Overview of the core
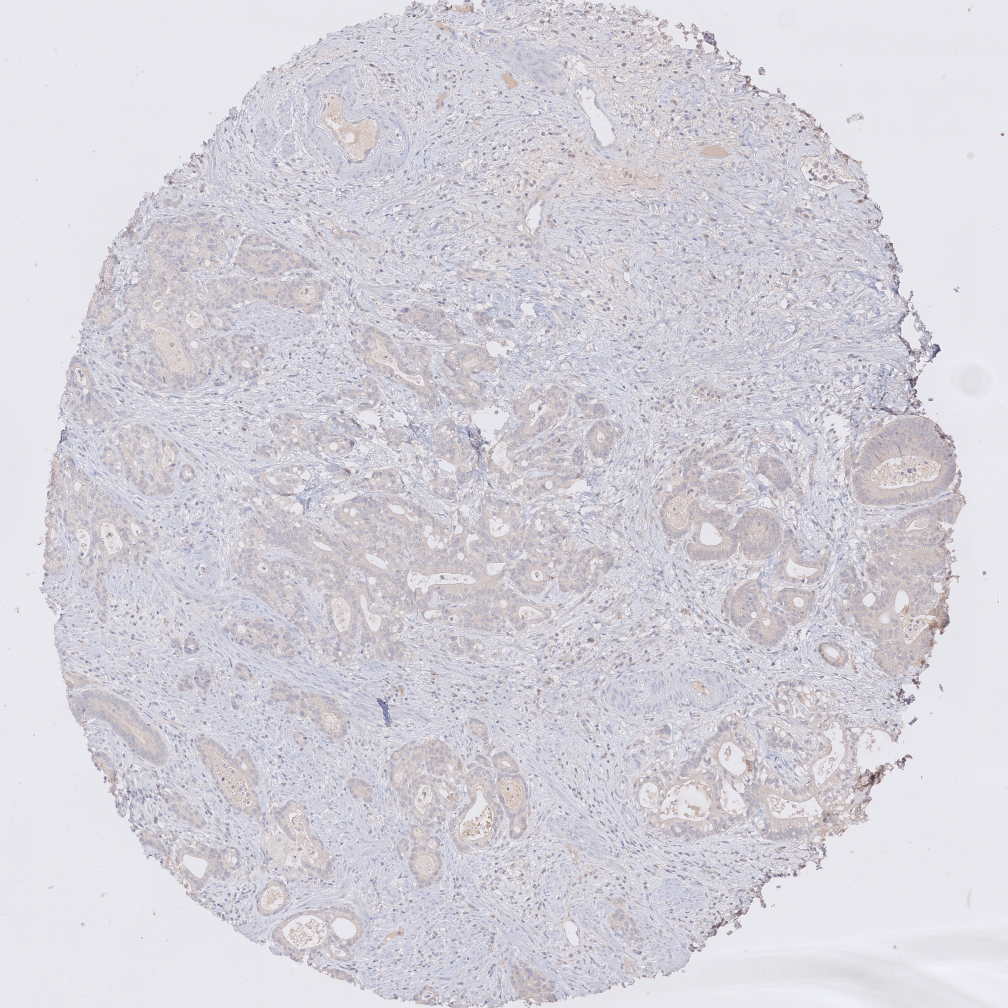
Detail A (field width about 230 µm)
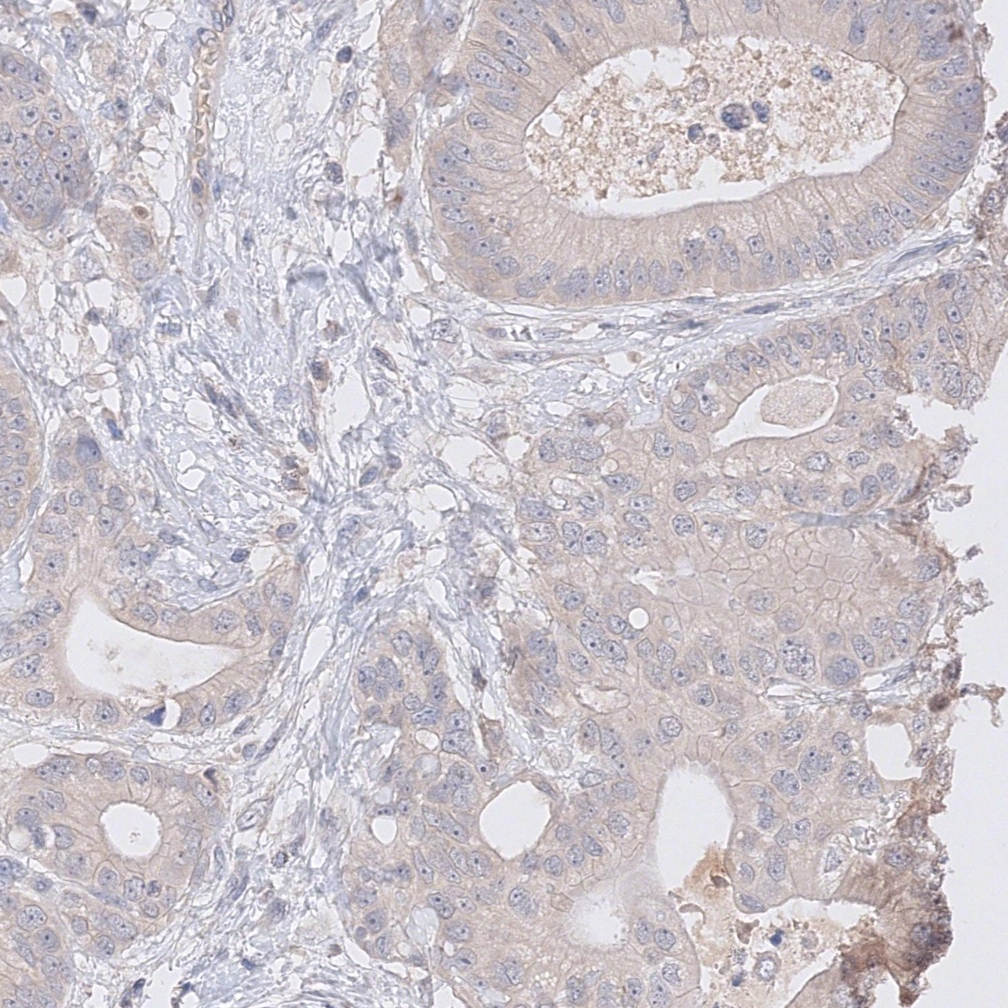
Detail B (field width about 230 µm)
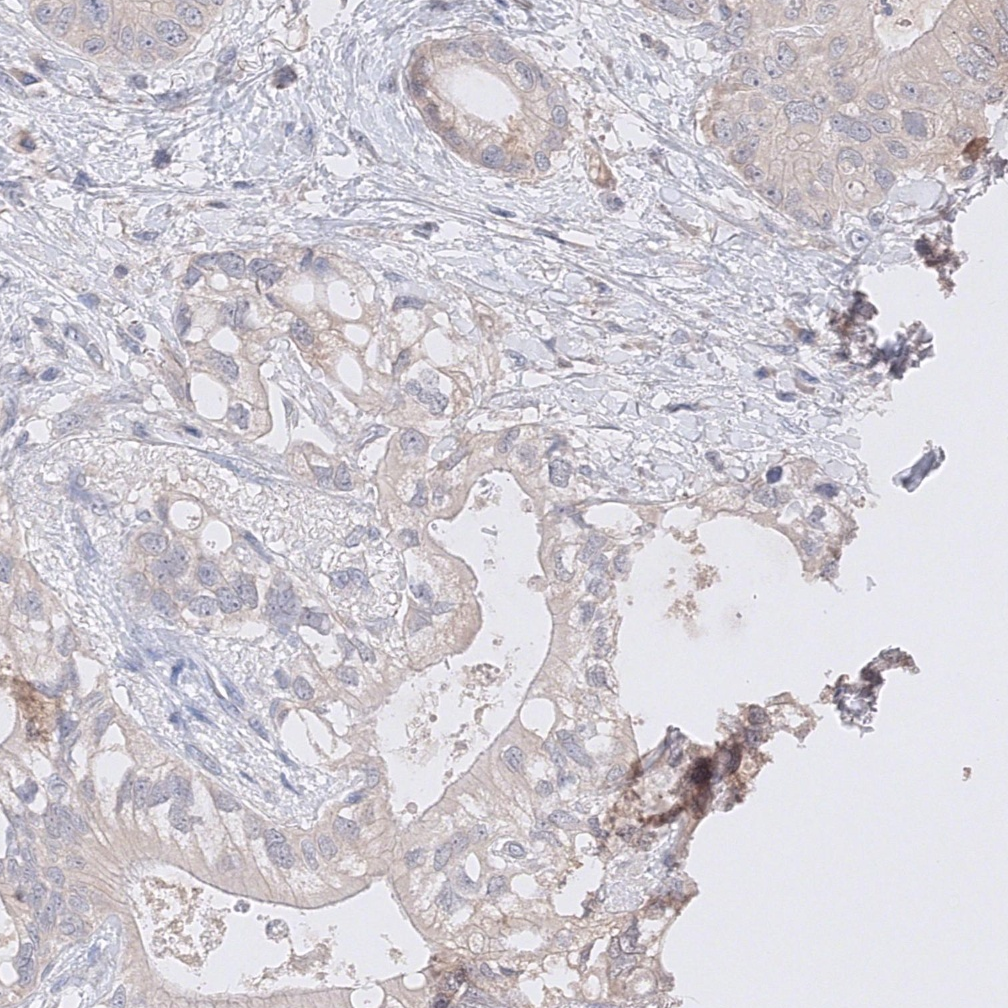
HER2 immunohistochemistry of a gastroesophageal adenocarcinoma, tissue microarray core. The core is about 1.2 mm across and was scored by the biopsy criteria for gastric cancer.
HER2 status: negative